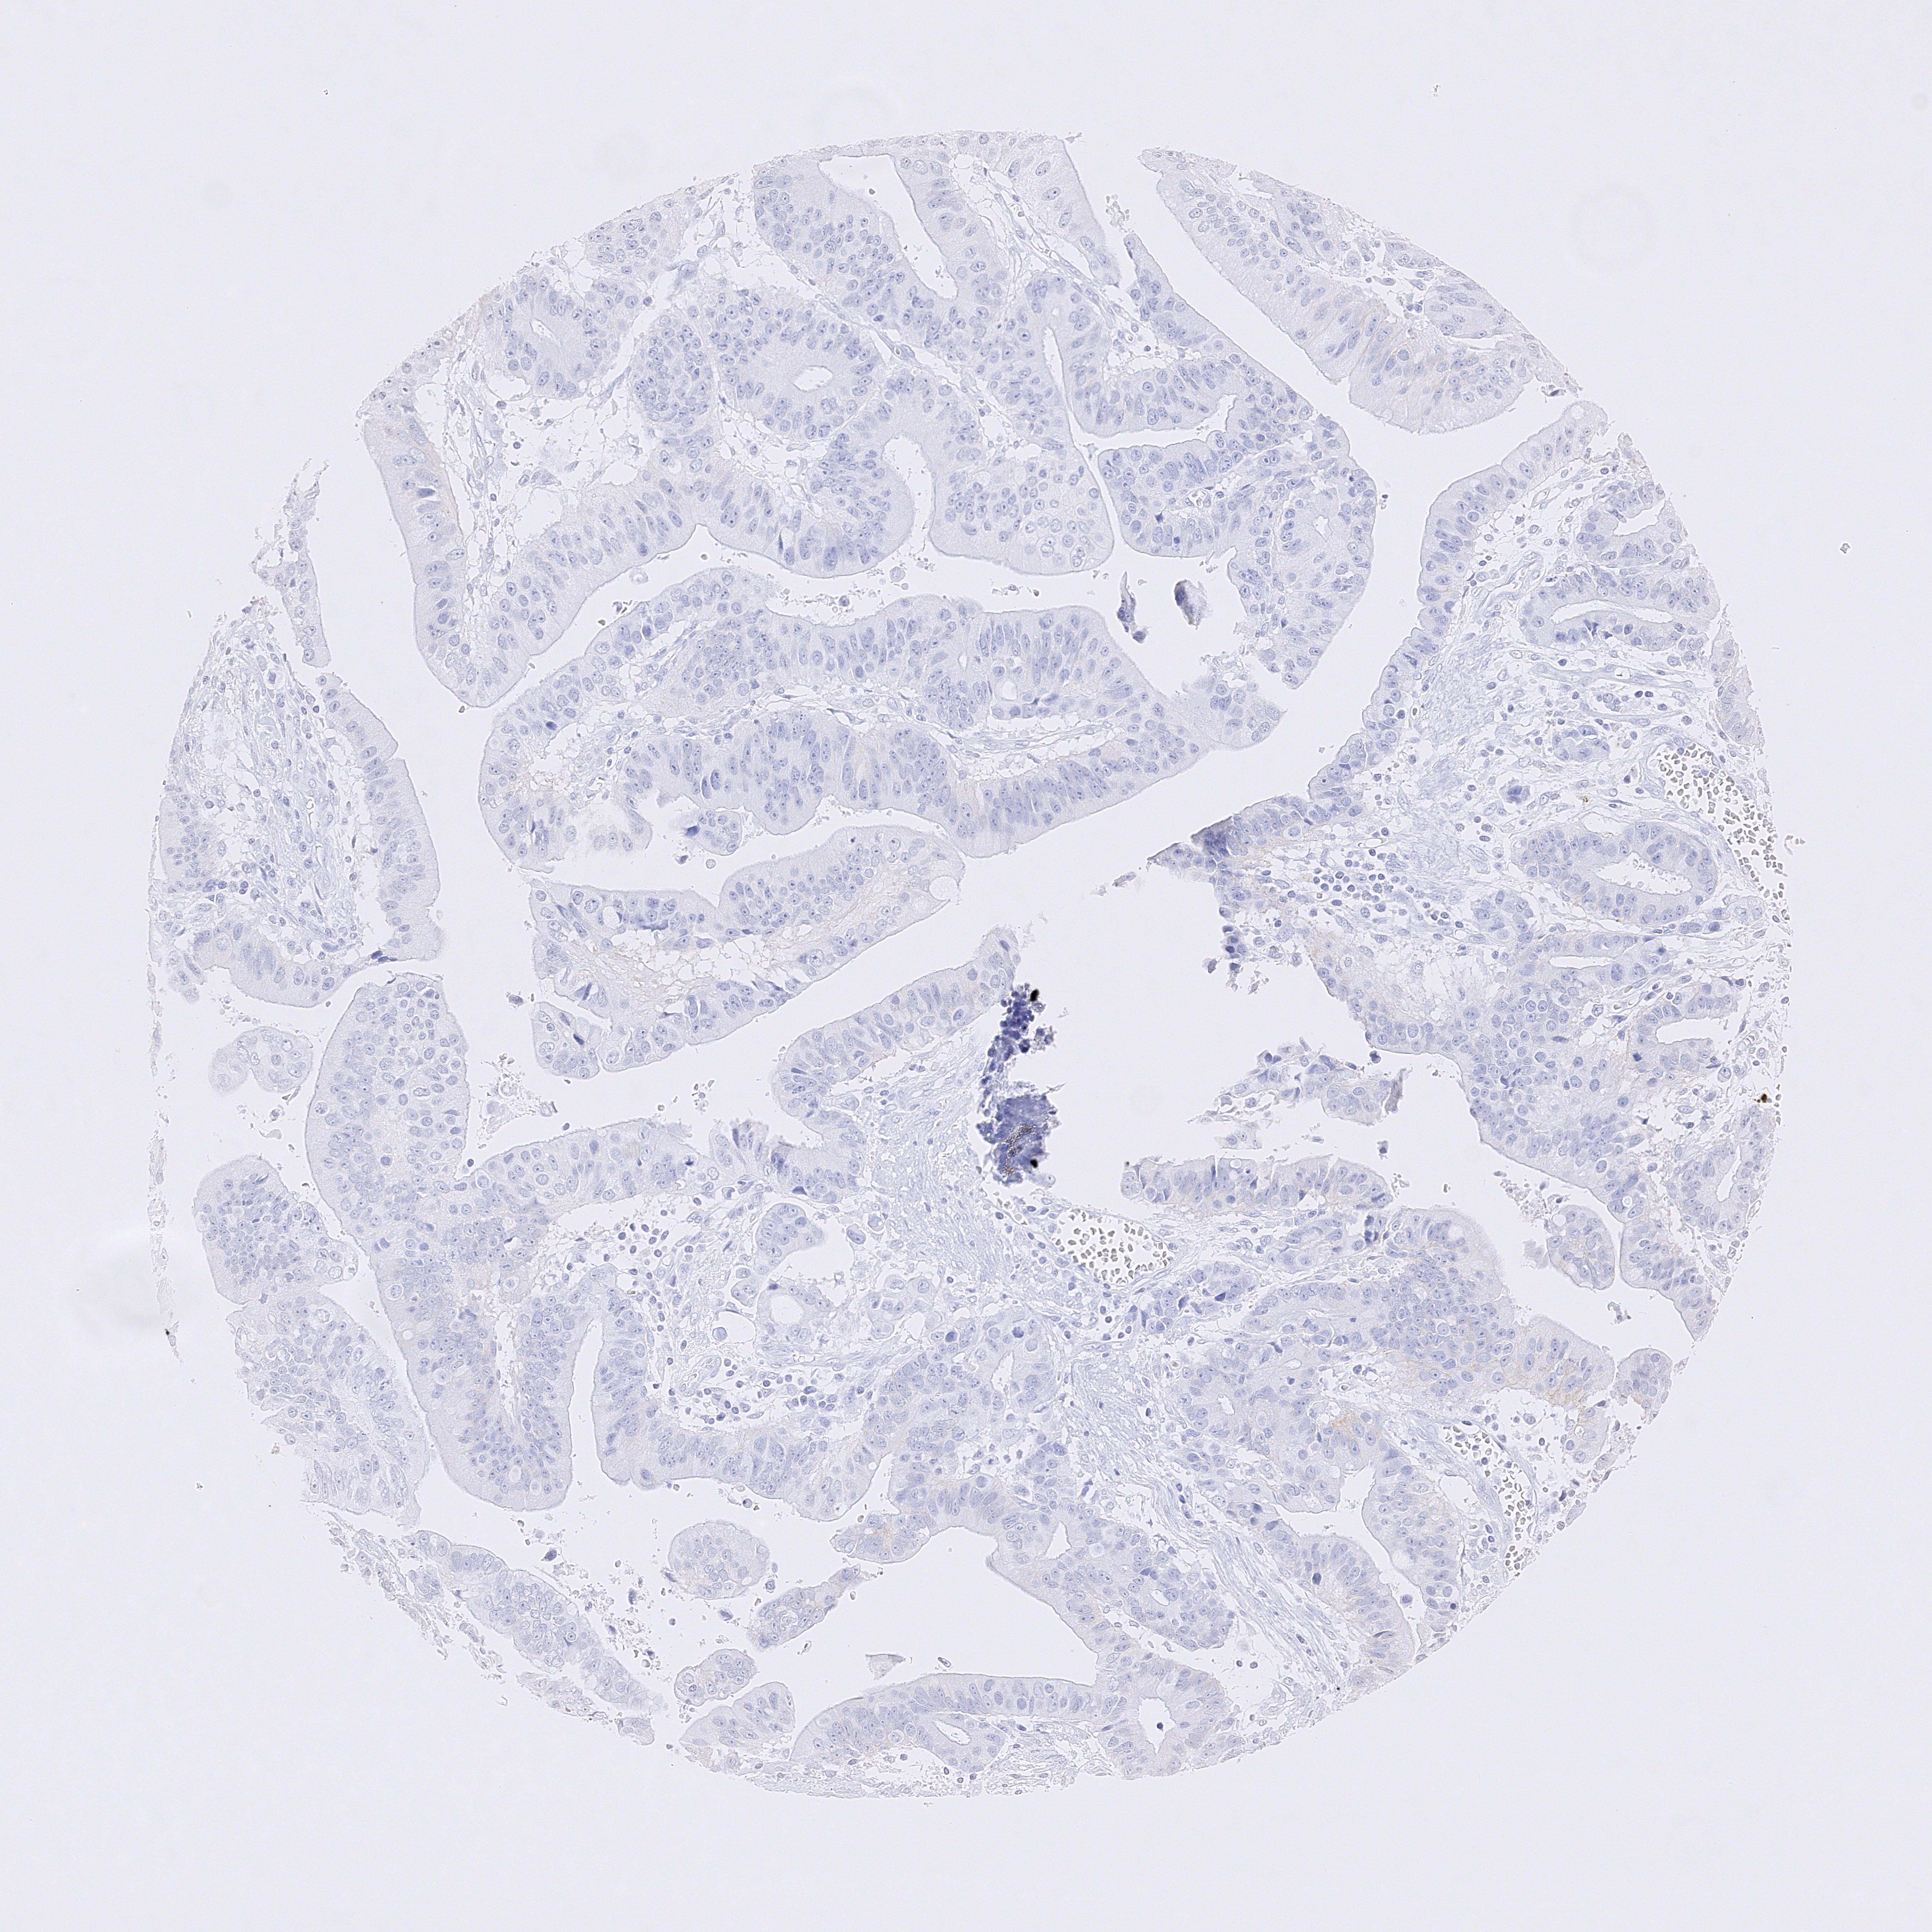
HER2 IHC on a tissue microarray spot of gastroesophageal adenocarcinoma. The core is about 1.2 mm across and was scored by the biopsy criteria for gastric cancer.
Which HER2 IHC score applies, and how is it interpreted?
IHC score: 0 (negative).